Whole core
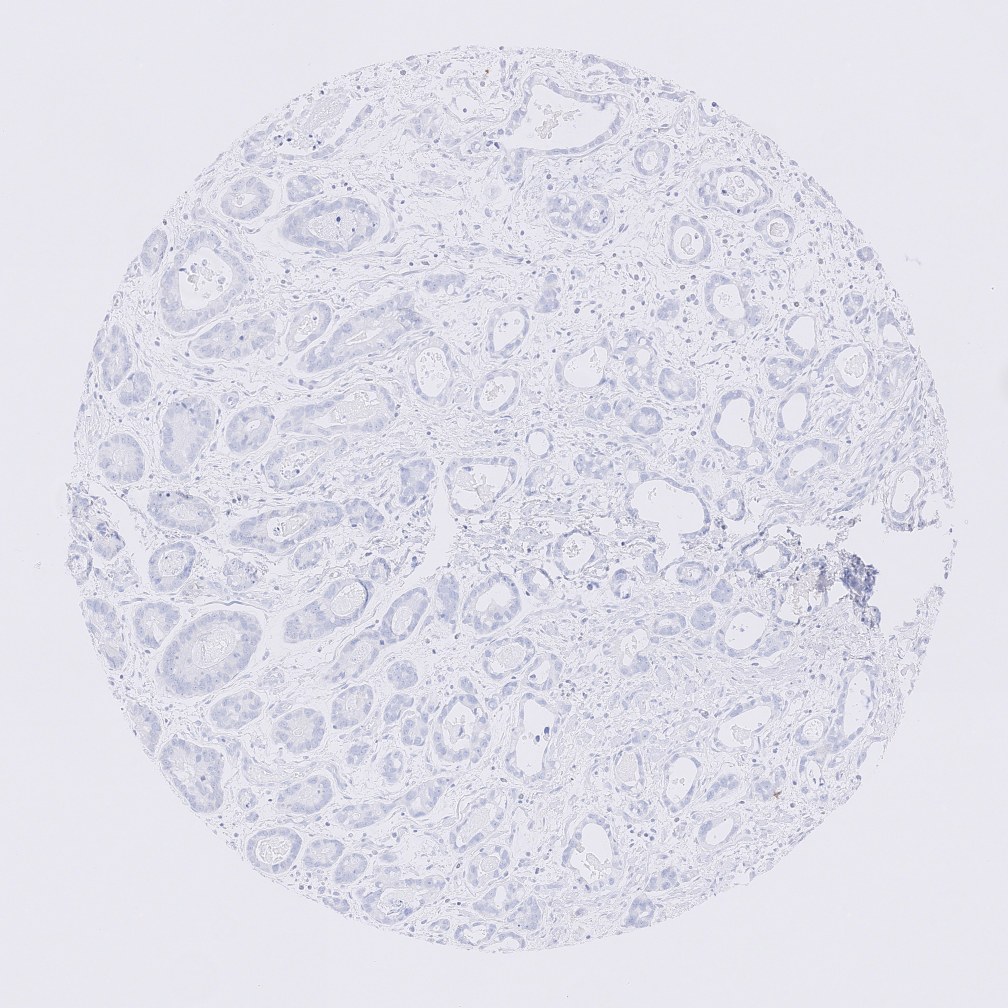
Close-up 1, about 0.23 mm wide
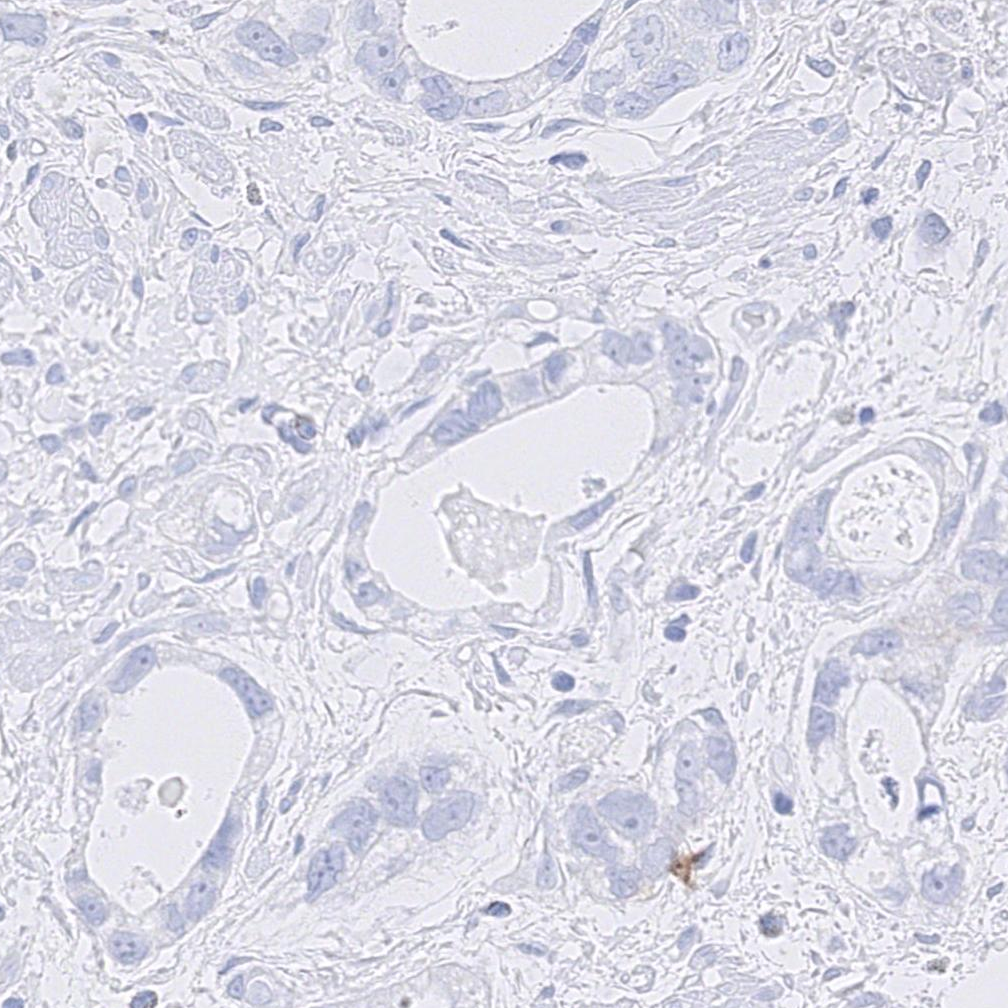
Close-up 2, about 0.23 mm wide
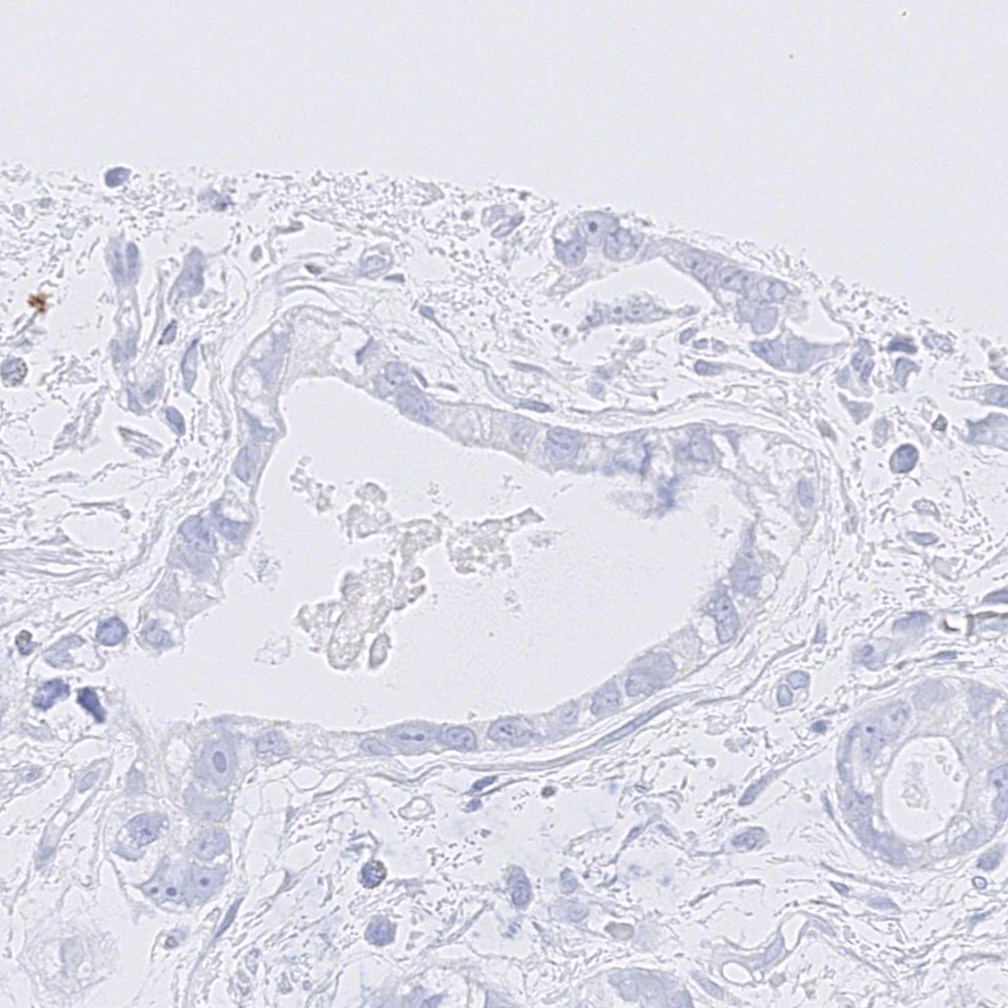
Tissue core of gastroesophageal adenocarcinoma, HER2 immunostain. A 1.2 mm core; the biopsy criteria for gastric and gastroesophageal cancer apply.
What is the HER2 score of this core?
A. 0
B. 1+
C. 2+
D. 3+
A. 0